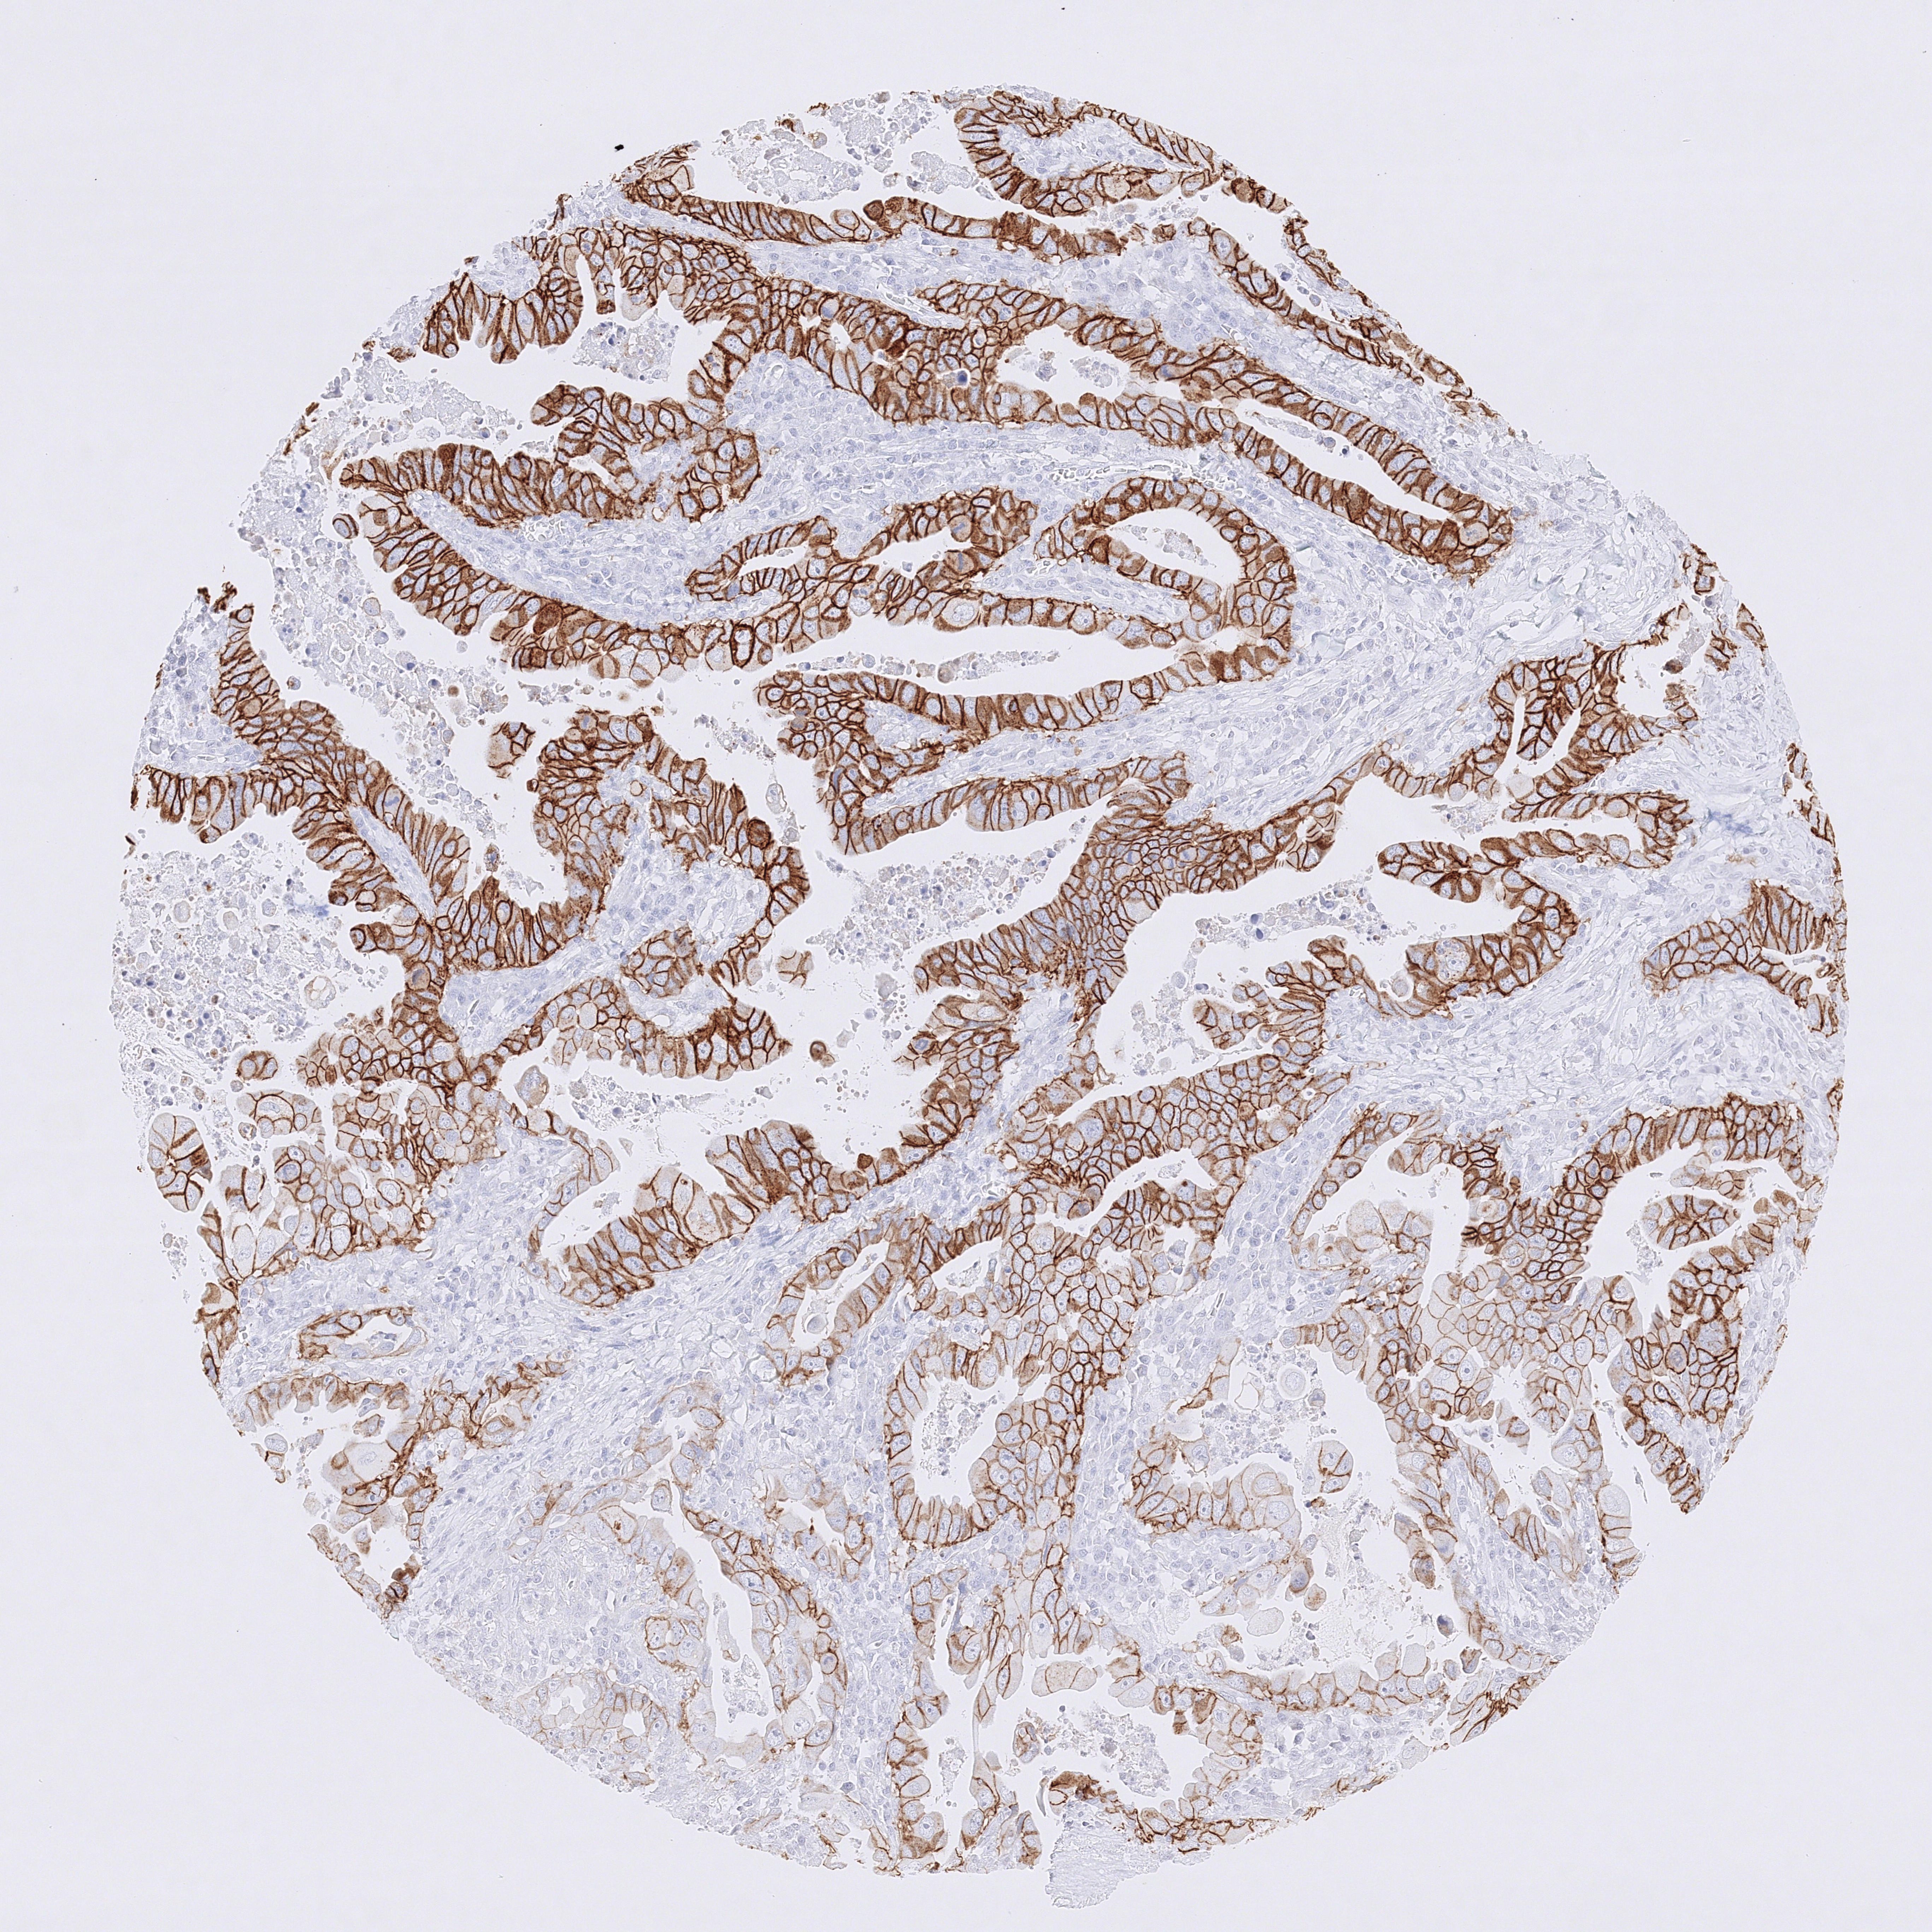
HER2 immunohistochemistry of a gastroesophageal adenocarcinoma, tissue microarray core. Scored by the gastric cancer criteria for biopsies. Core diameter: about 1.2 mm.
Positive for HER2 by immunohistochemistry (score 3+).